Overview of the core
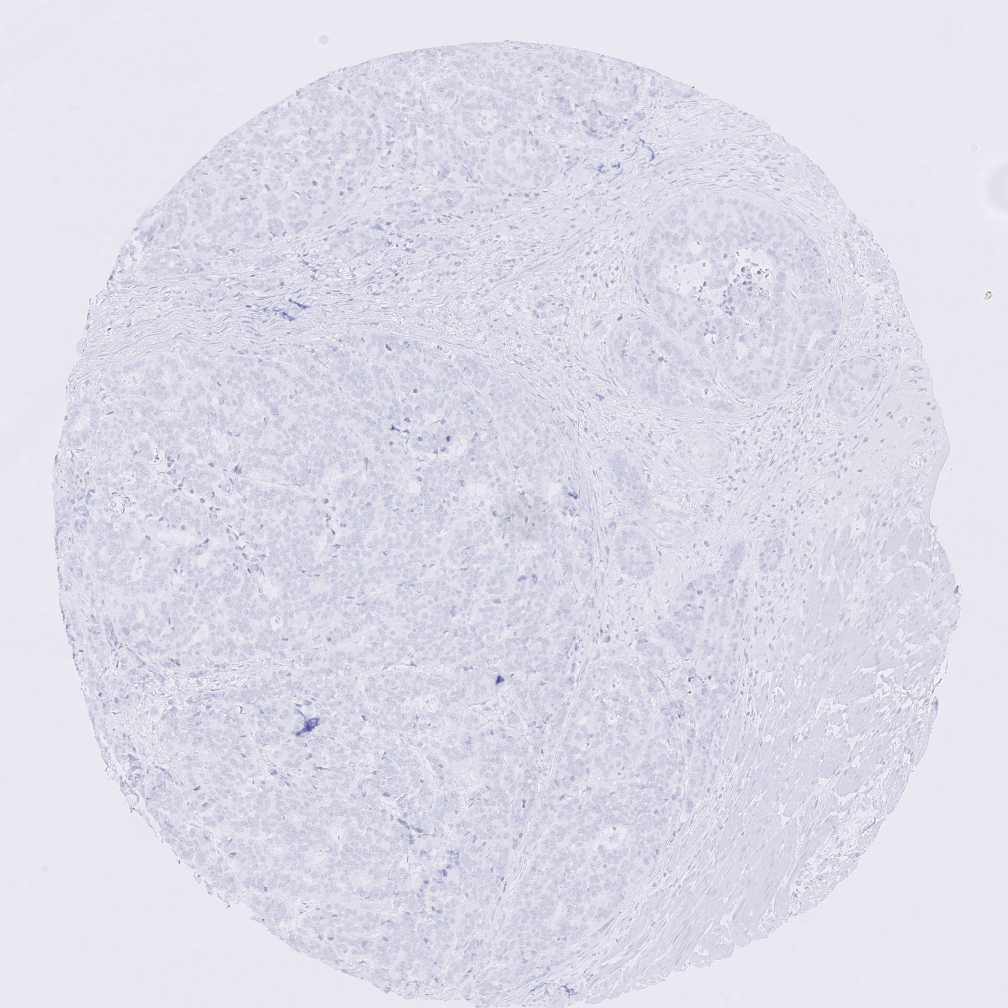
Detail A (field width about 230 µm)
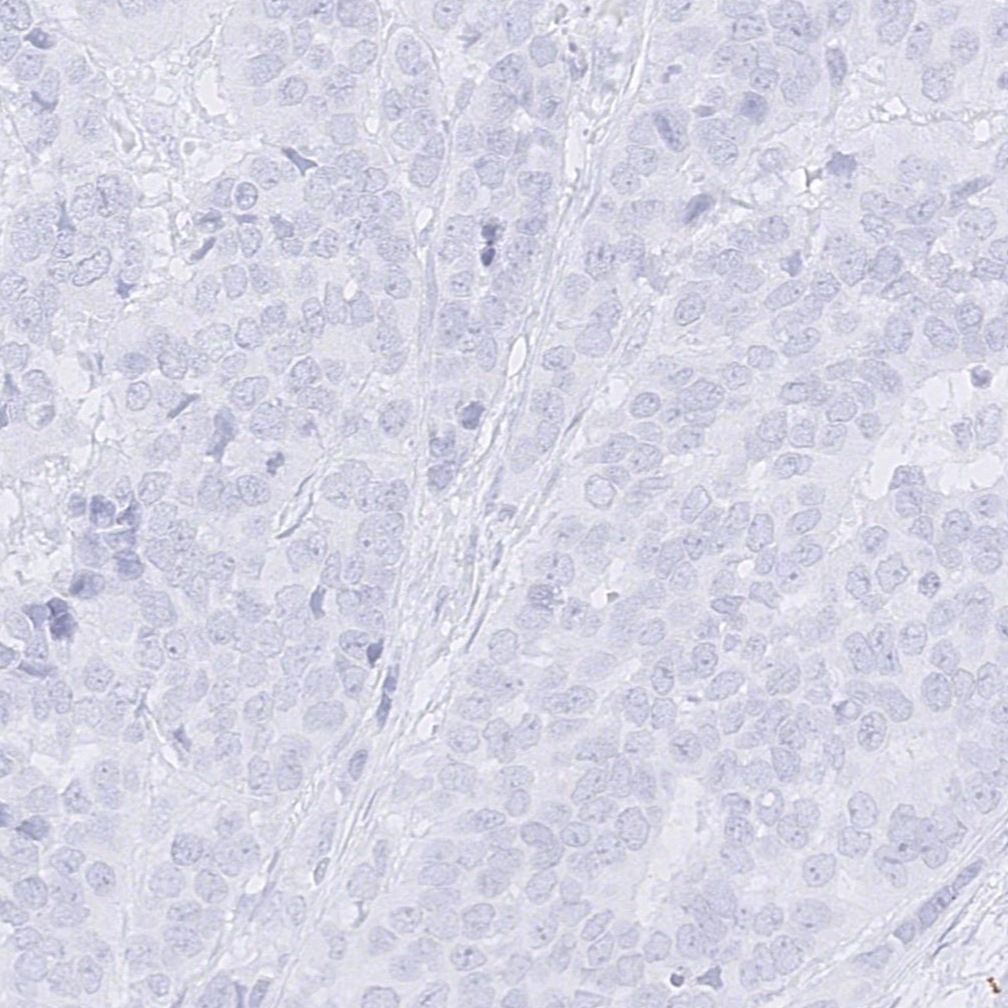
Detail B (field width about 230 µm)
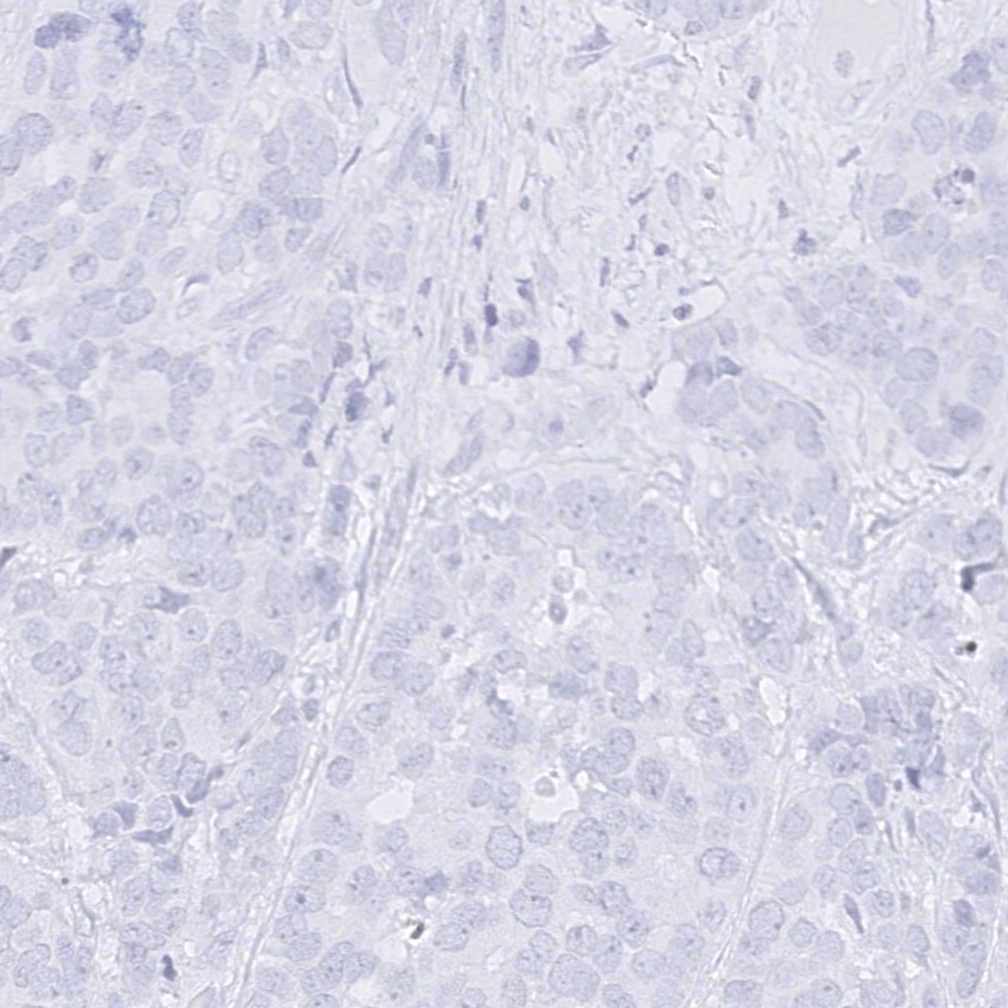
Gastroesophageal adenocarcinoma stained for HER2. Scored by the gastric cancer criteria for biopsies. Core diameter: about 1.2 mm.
HER2 score: 0
Interpretation: negative